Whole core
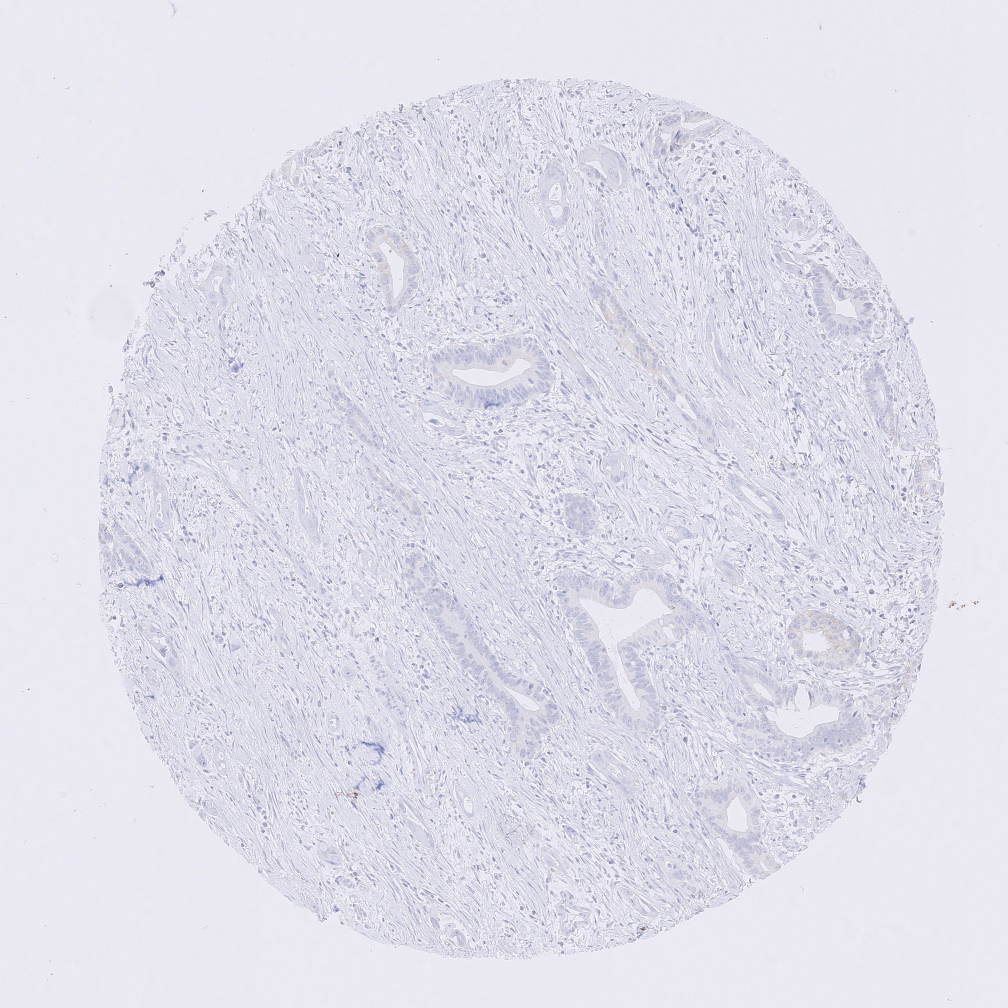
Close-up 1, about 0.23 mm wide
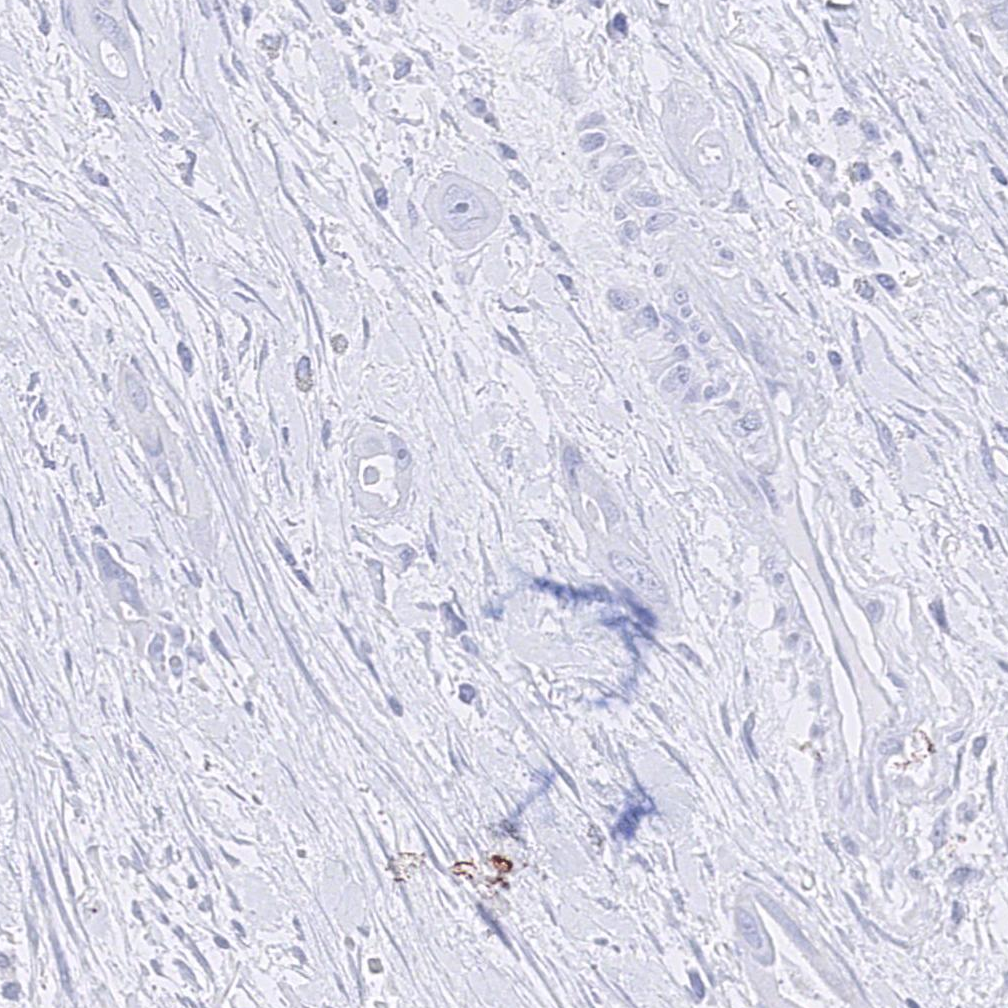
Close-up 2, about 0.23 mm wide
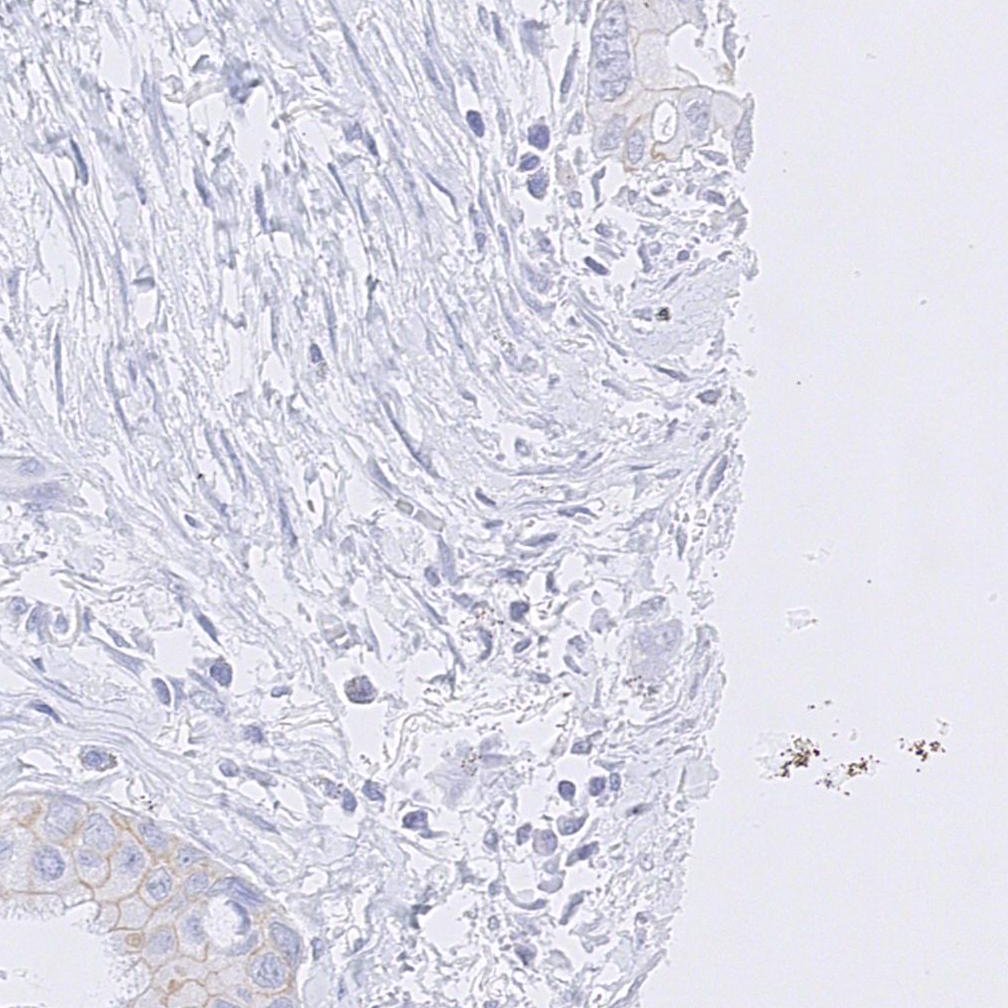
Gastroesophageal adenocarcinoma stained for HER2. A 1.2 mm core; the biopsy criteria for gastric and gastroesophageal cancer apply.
IHC score: 0
Interpretation: negative